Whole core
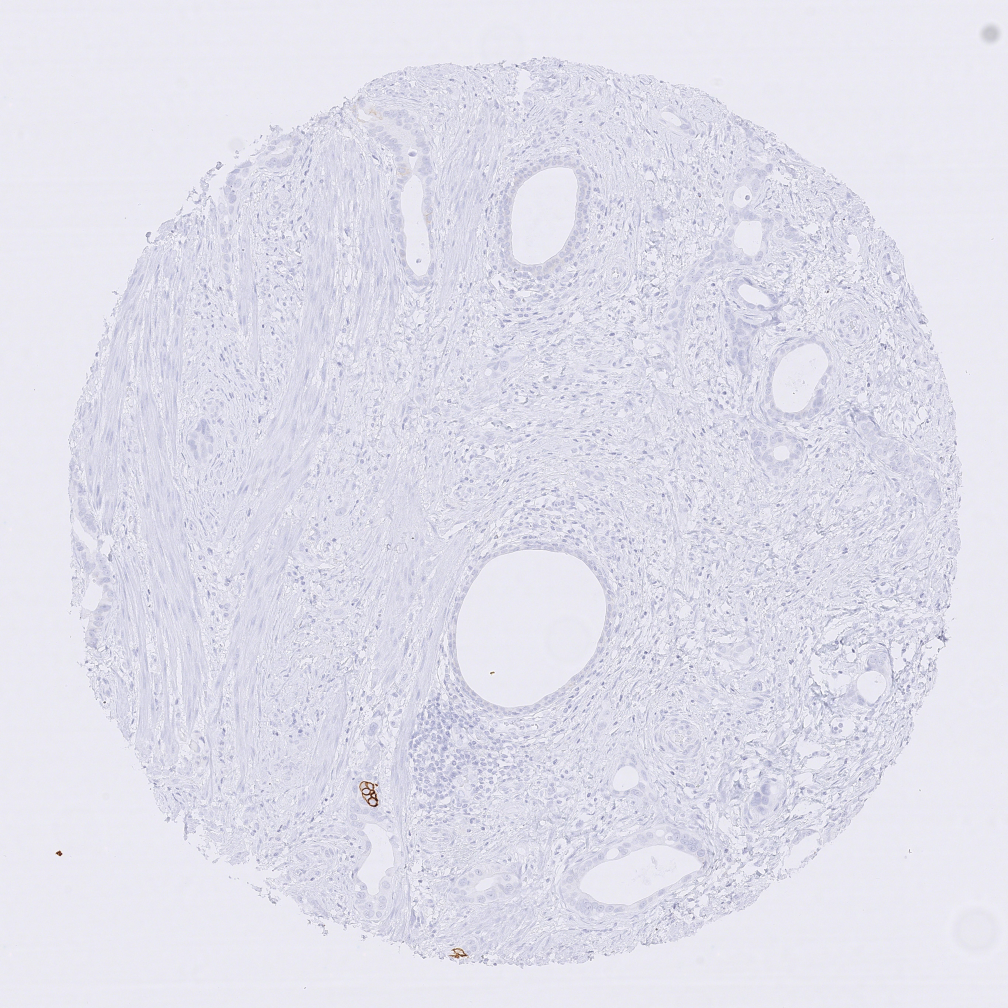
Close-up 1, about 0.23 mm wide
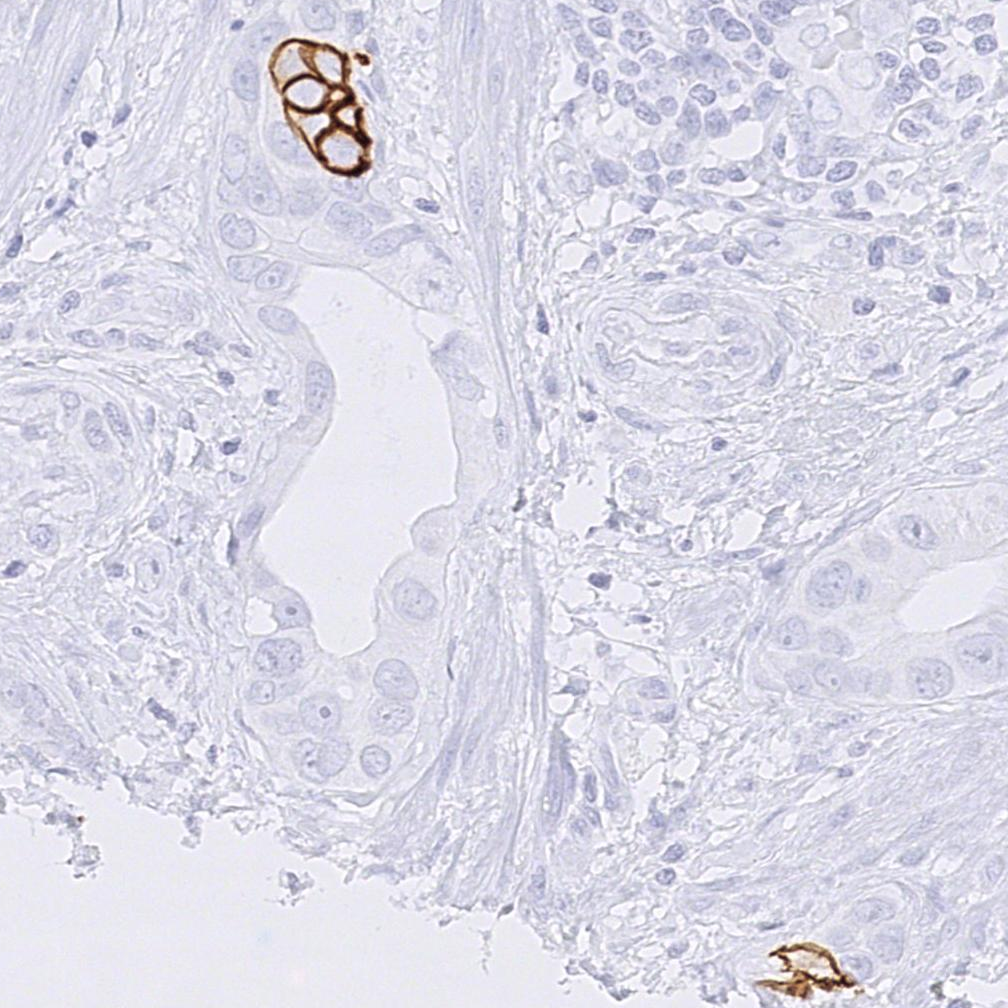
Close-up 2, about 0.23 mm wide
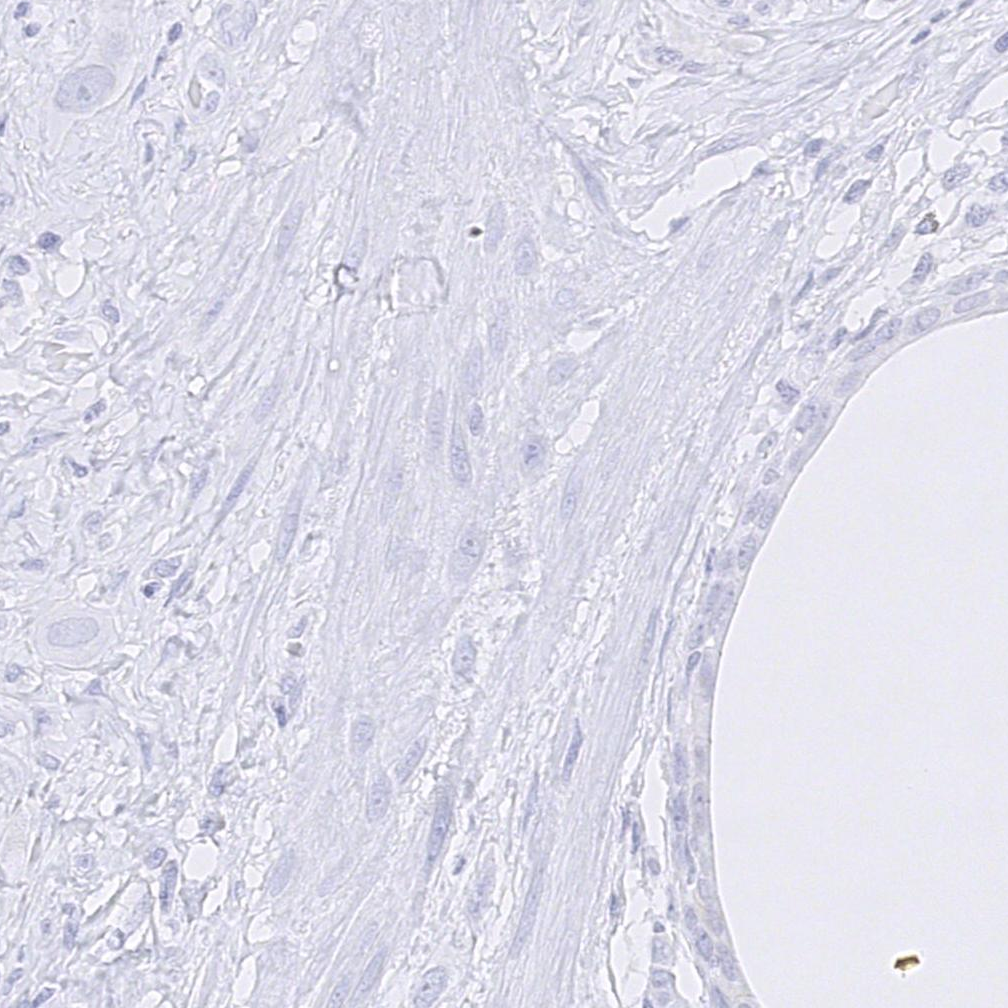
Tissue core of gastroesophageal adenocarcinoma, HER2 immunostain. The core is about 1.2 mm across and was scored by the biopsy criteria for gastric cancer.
Negative for HER2 by immunohistochemistry (score 0).